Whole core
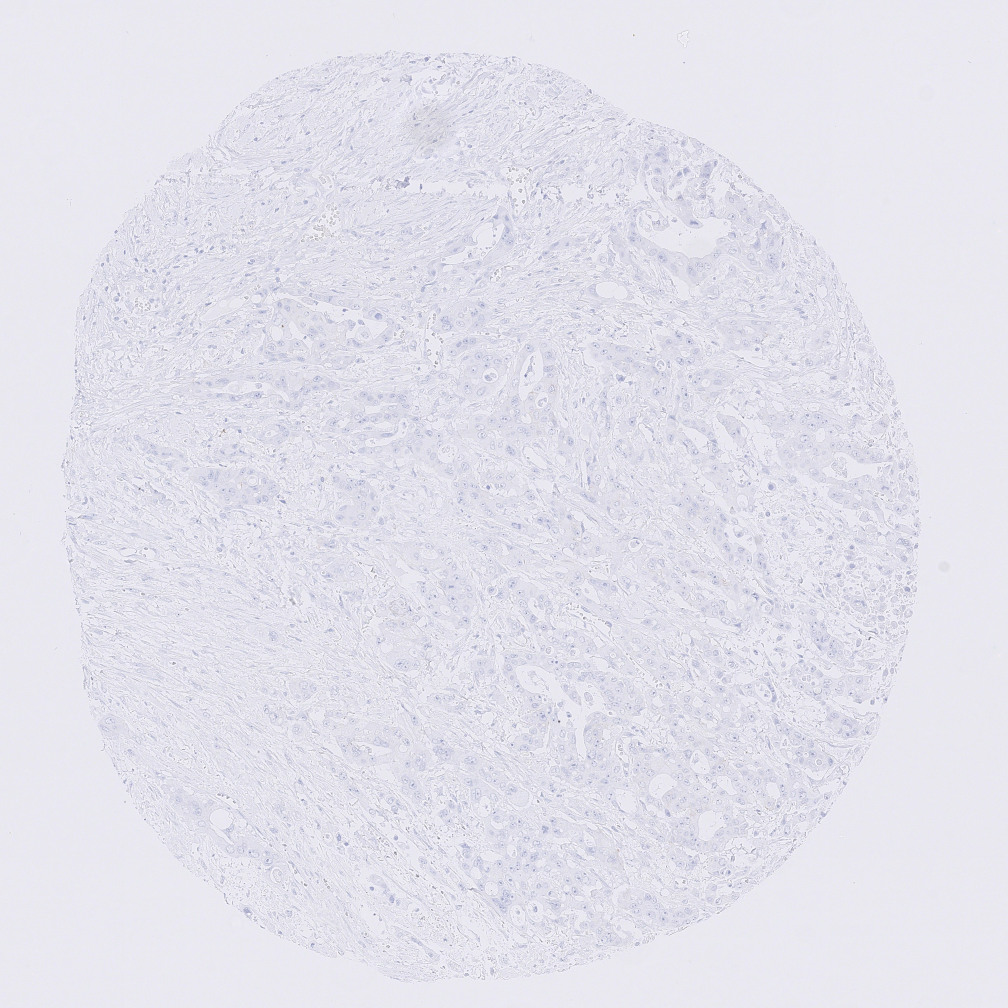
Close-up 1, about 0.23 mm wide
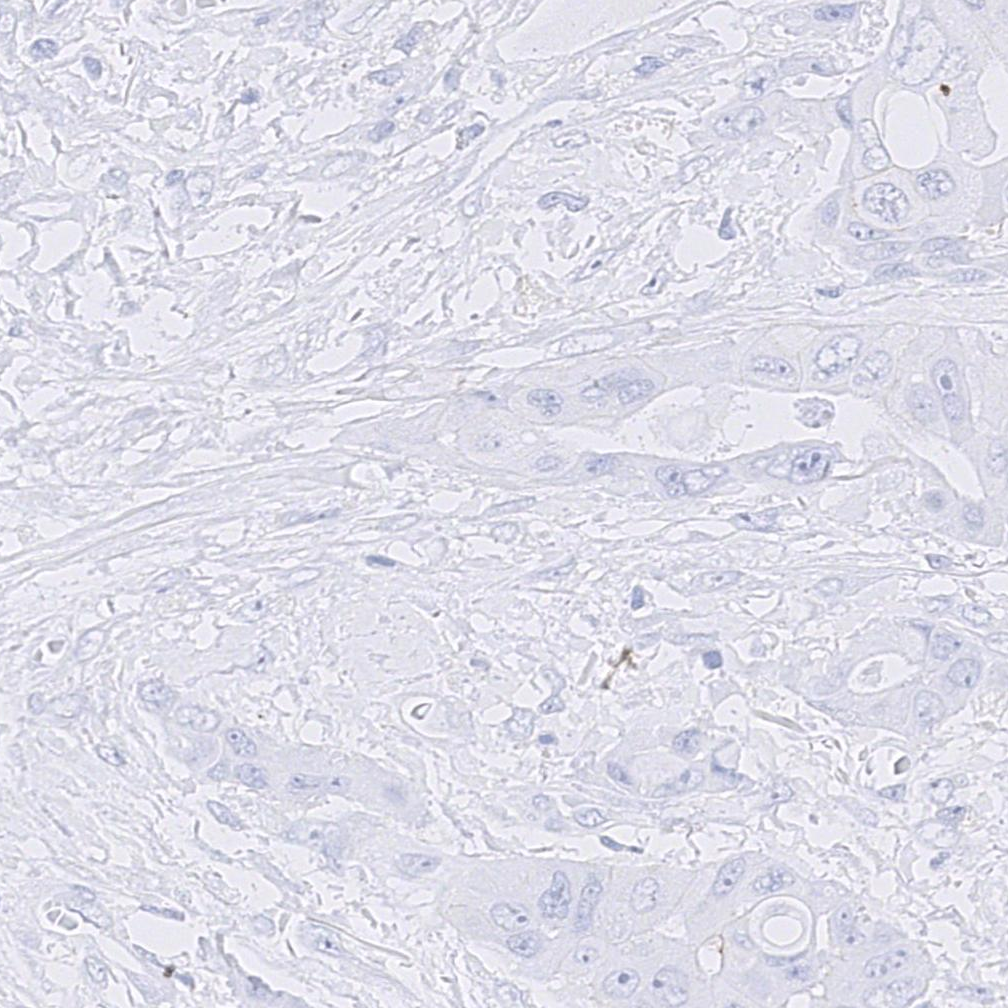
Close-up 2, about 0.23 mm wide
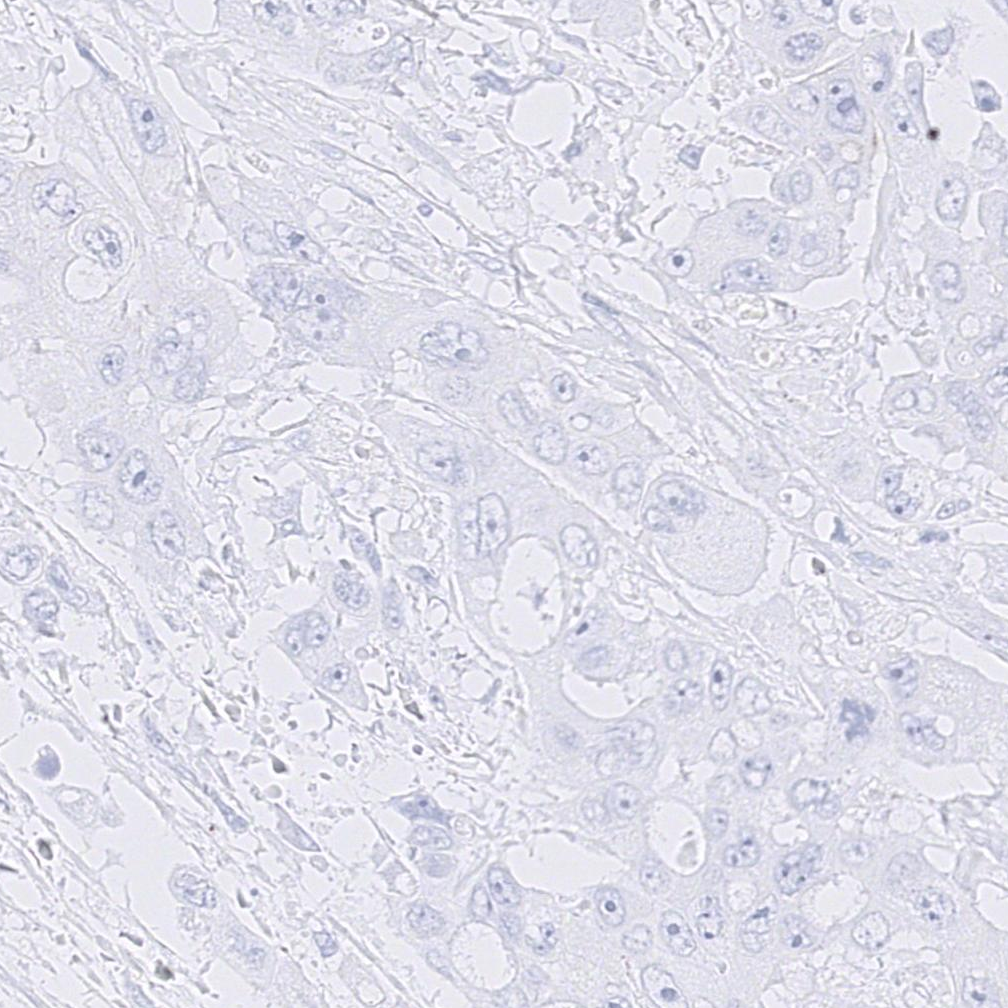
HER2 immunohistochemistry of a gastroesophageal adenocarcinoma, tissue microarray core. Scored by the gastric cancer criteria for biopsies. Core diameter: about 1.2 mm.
IHC score: 0
Interpretation: negative